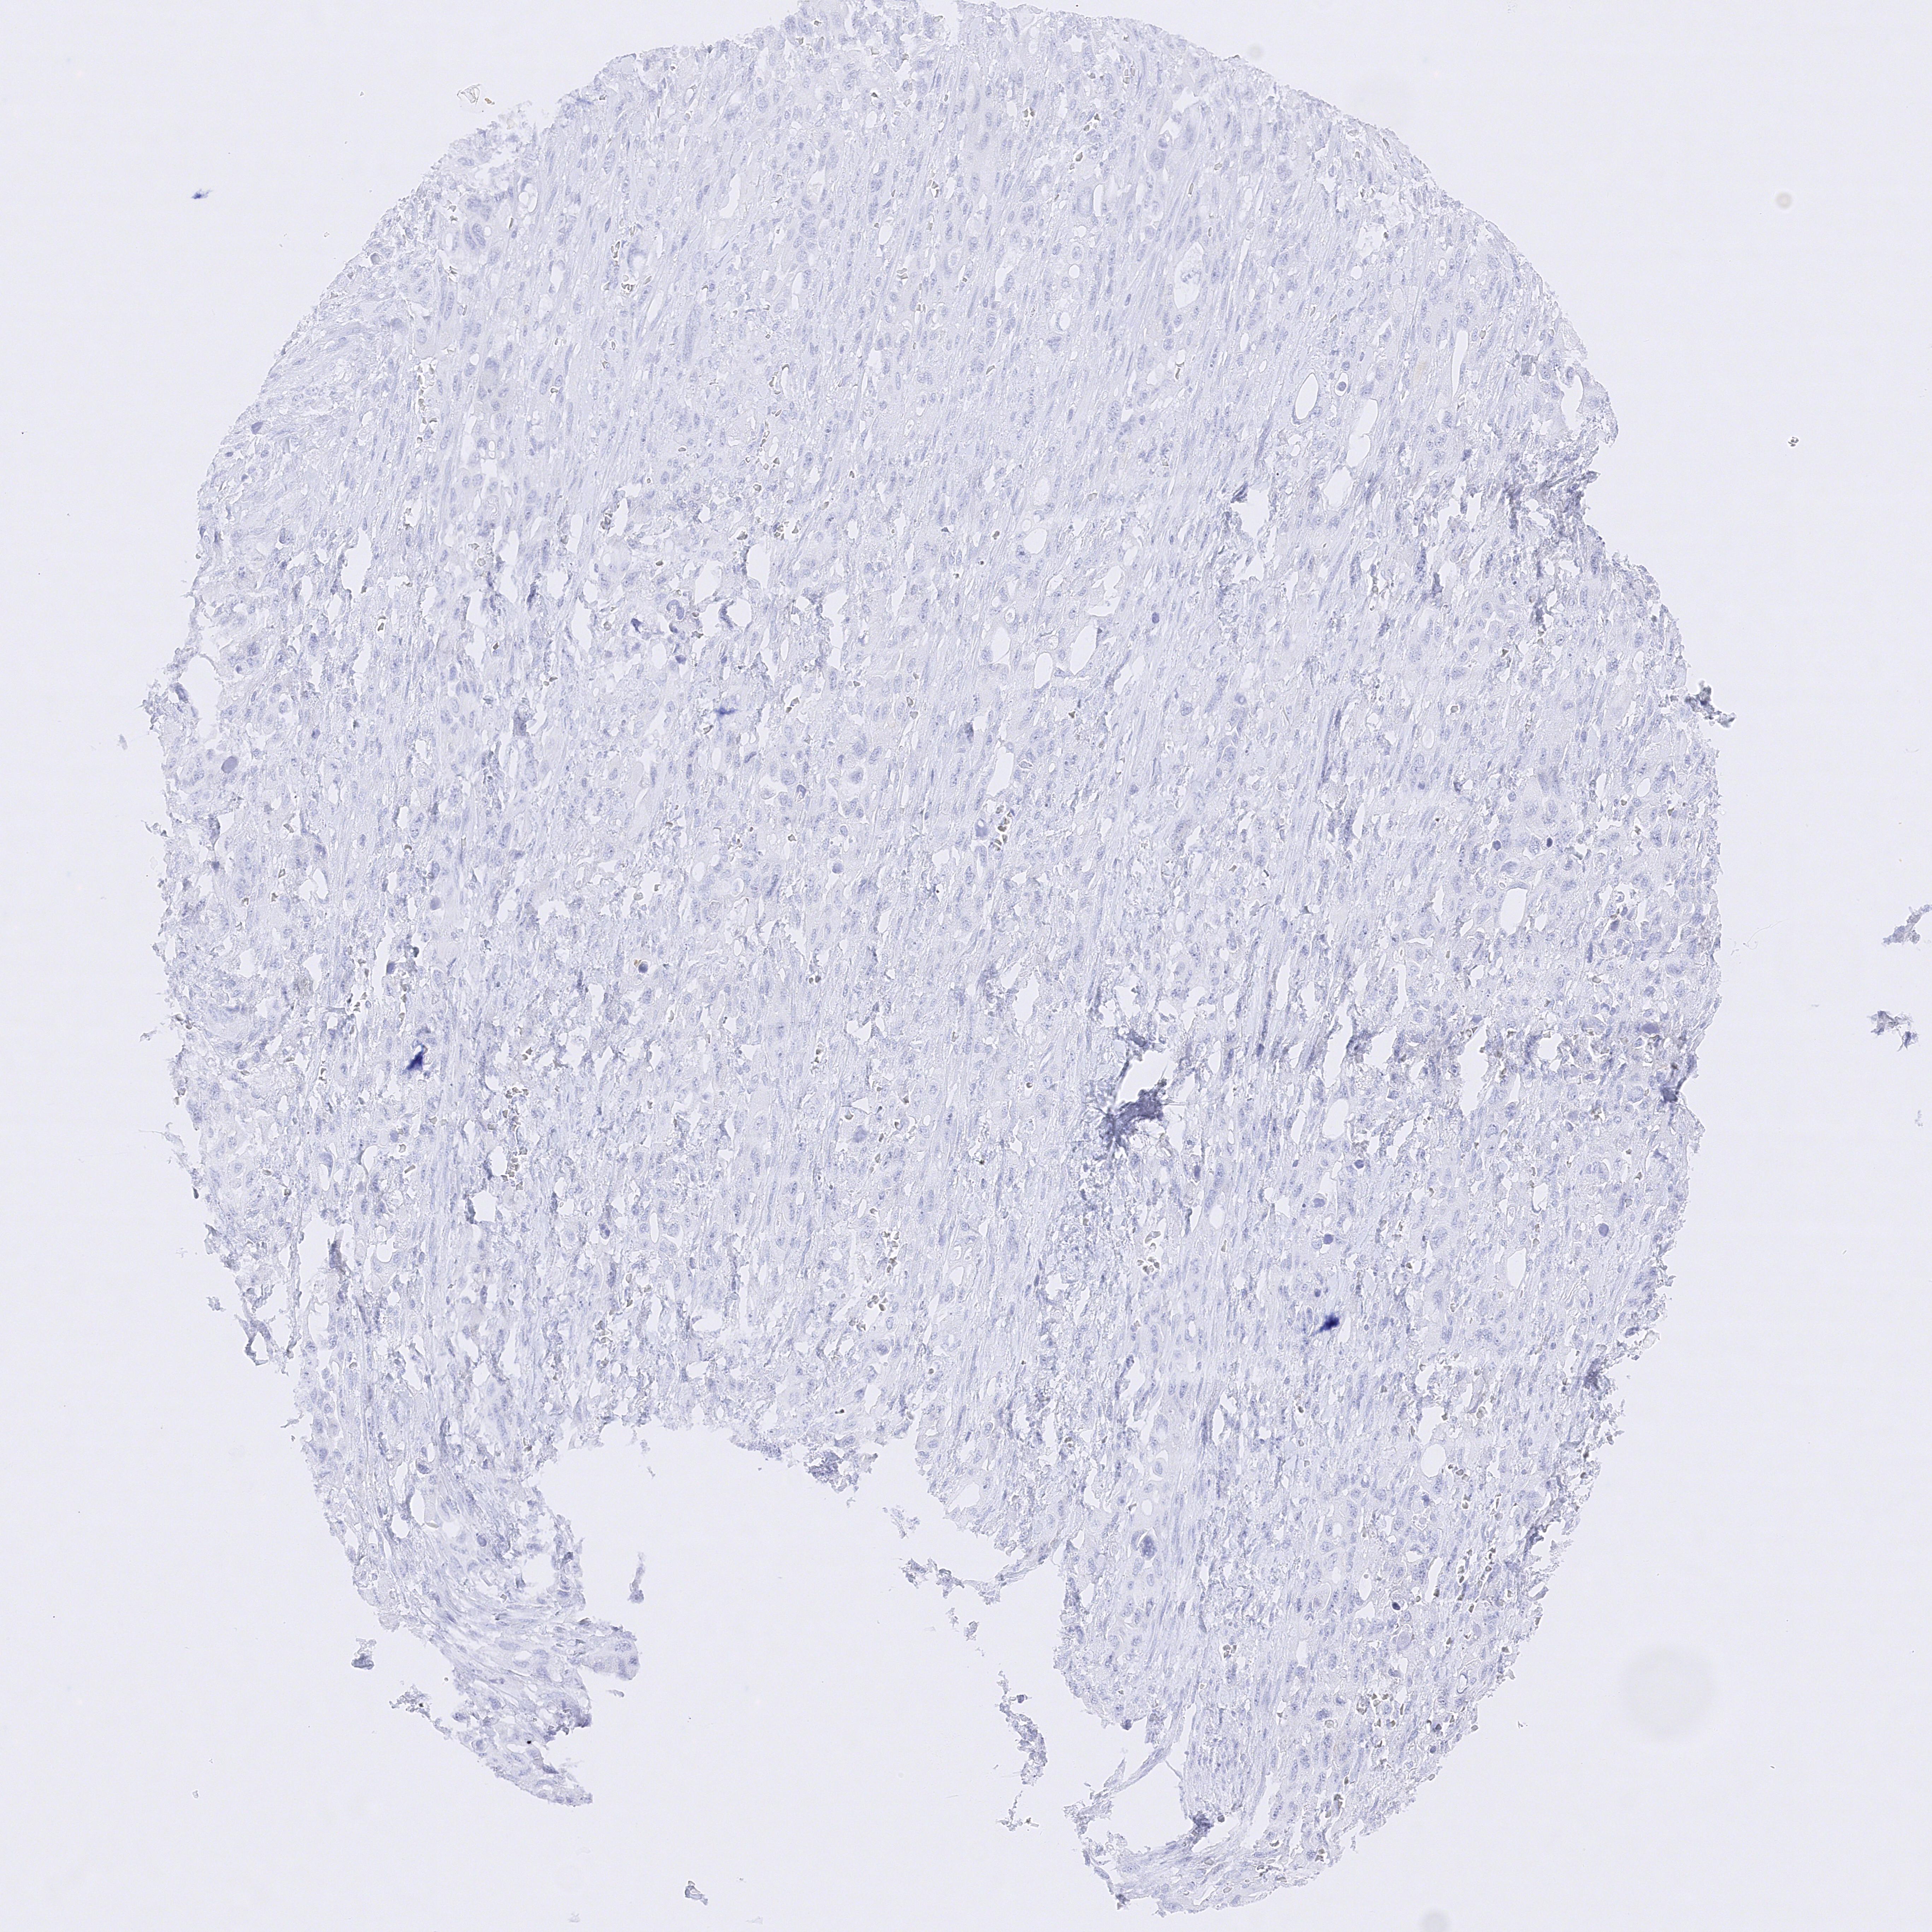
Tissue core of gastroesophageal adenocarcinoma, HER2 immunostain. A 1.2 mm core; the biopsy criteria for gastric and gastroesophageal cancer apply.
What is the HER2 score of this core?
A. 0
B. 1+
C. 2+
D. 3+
A. 0